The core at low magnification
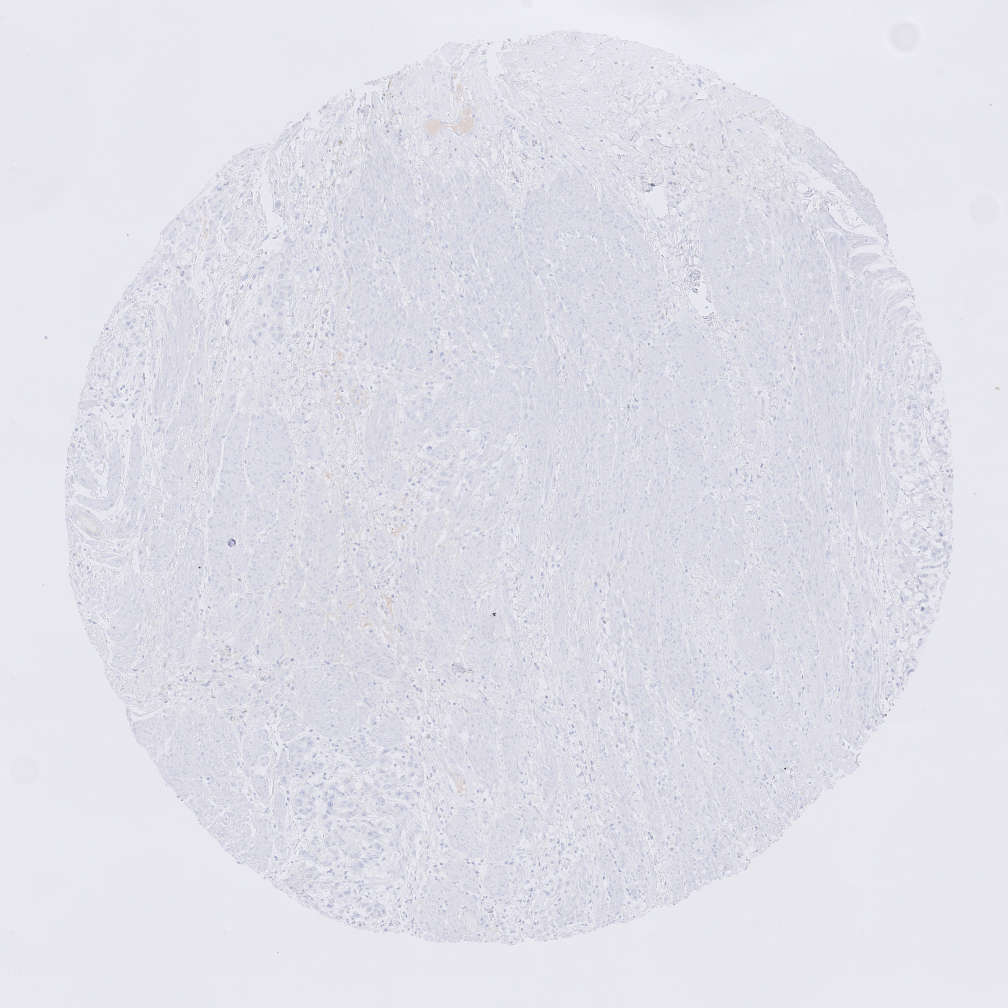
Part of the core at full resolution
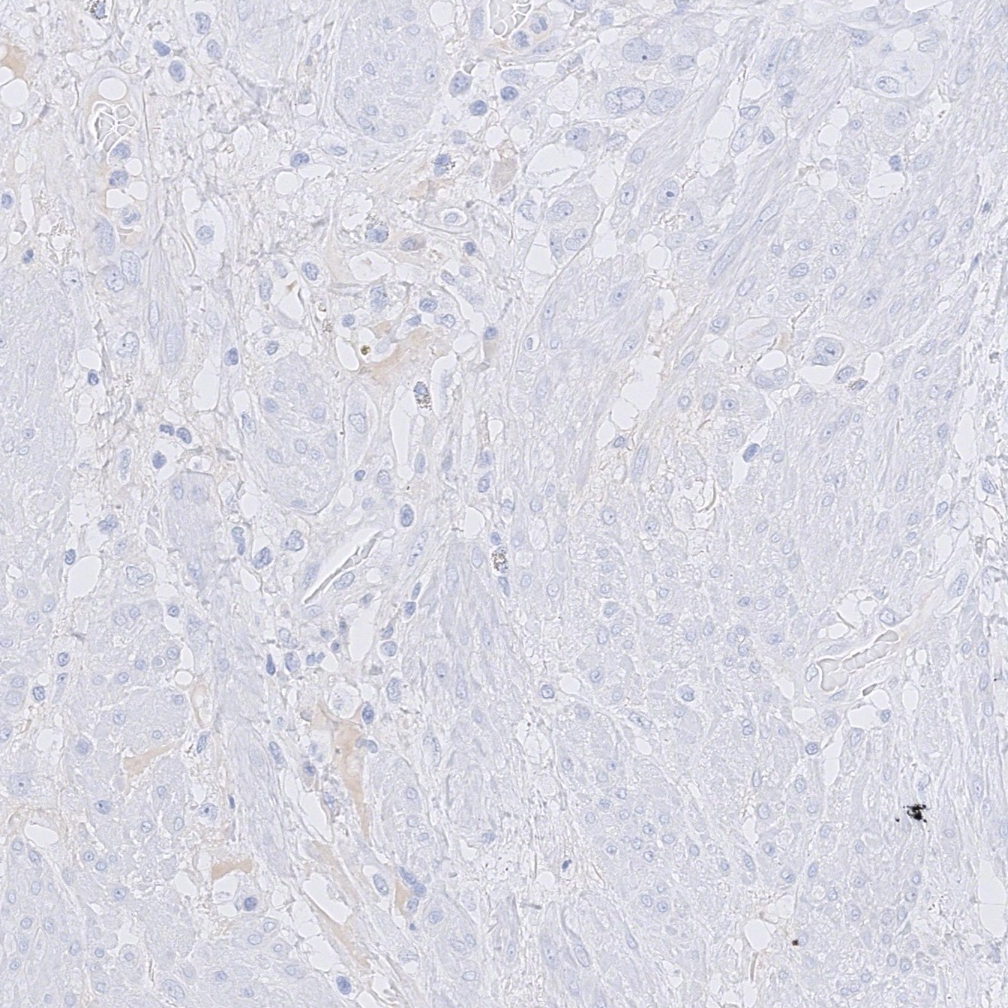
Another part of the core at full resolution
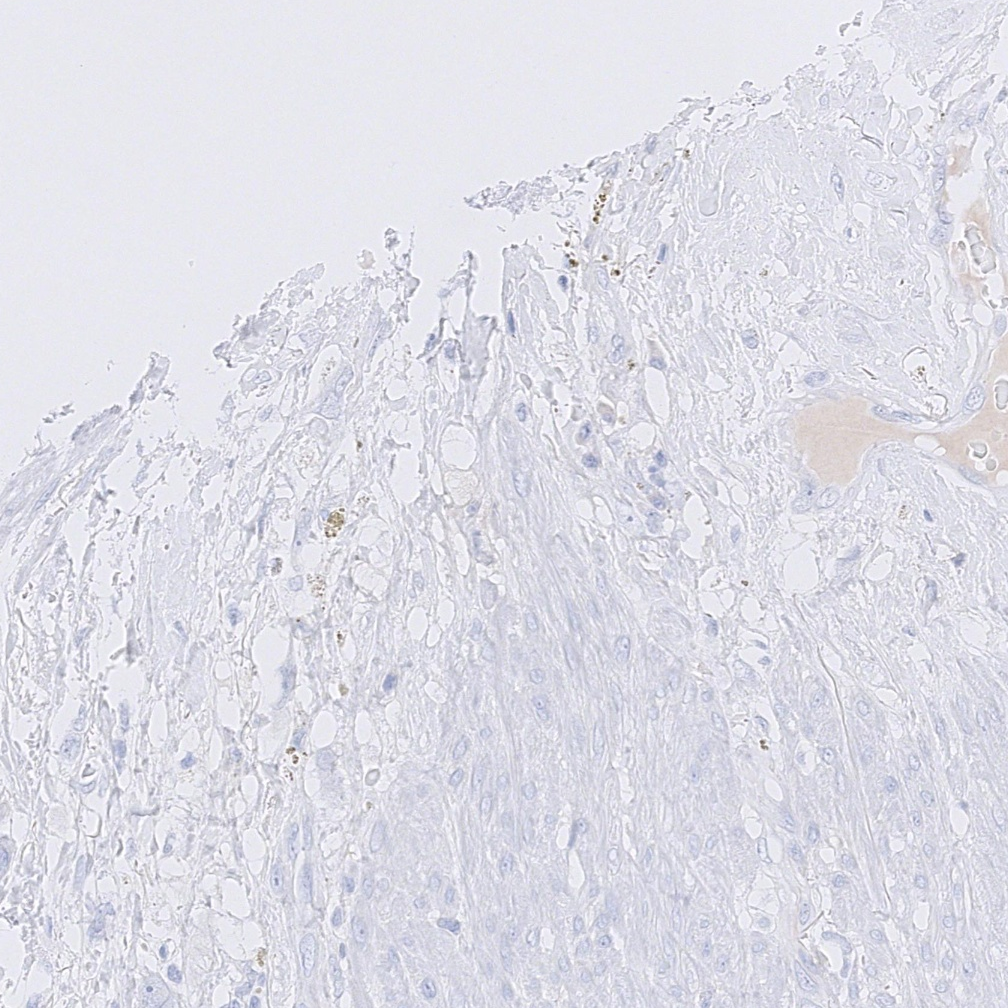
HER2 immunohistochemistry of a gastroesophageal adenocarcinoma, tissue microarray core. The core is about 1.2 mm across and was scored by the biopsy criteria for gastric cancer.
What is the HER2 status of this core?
HER2 status: negative.